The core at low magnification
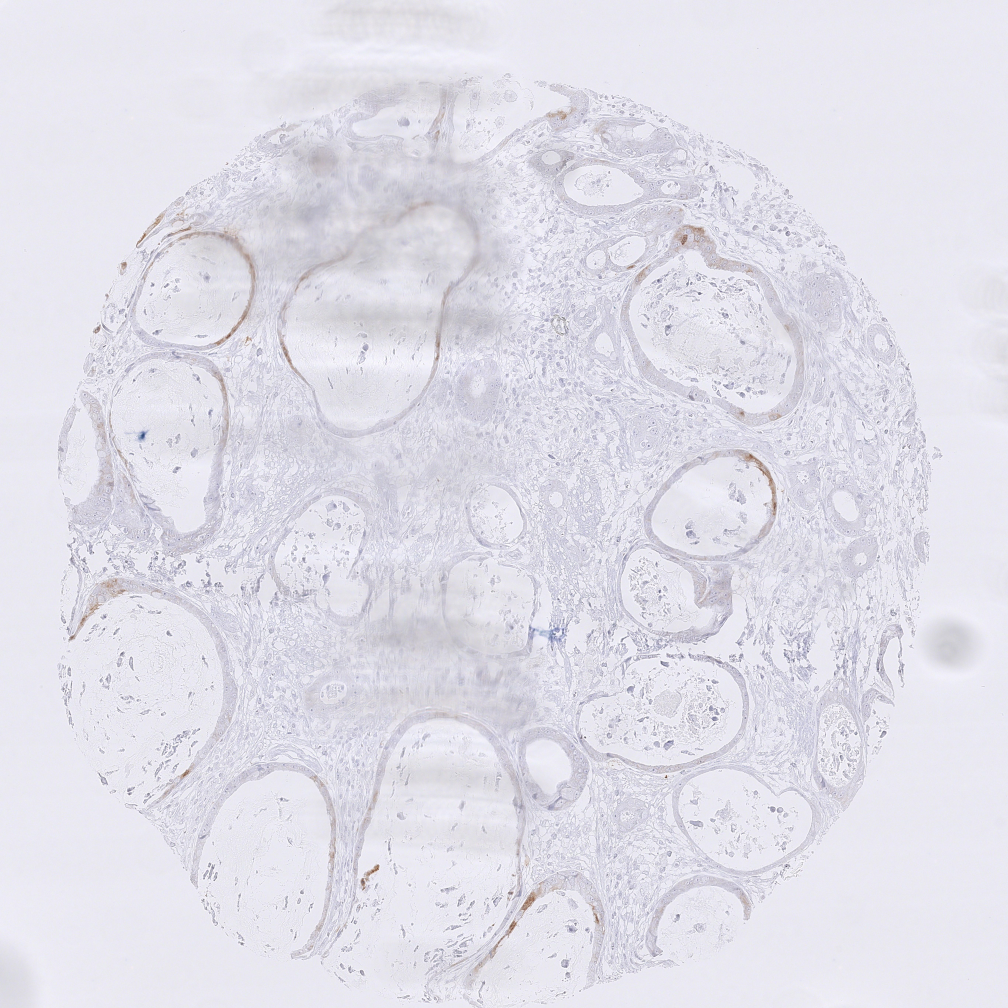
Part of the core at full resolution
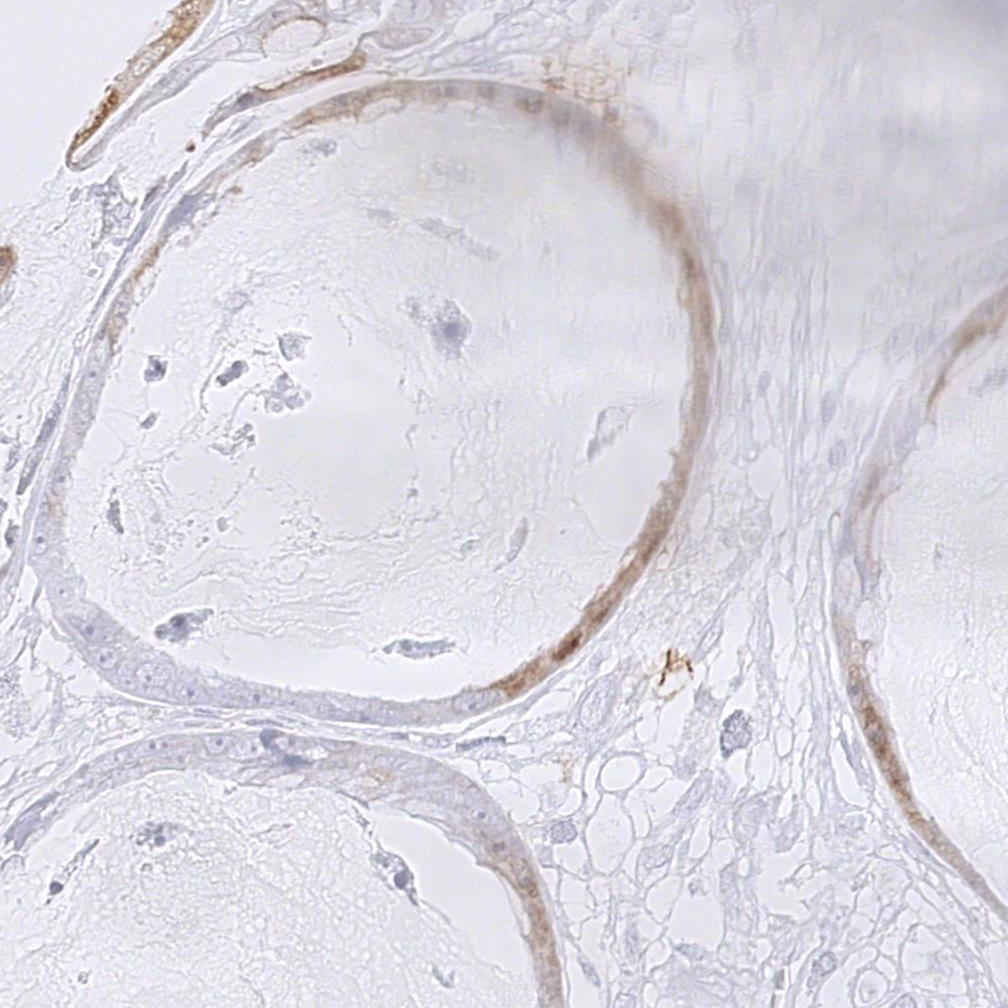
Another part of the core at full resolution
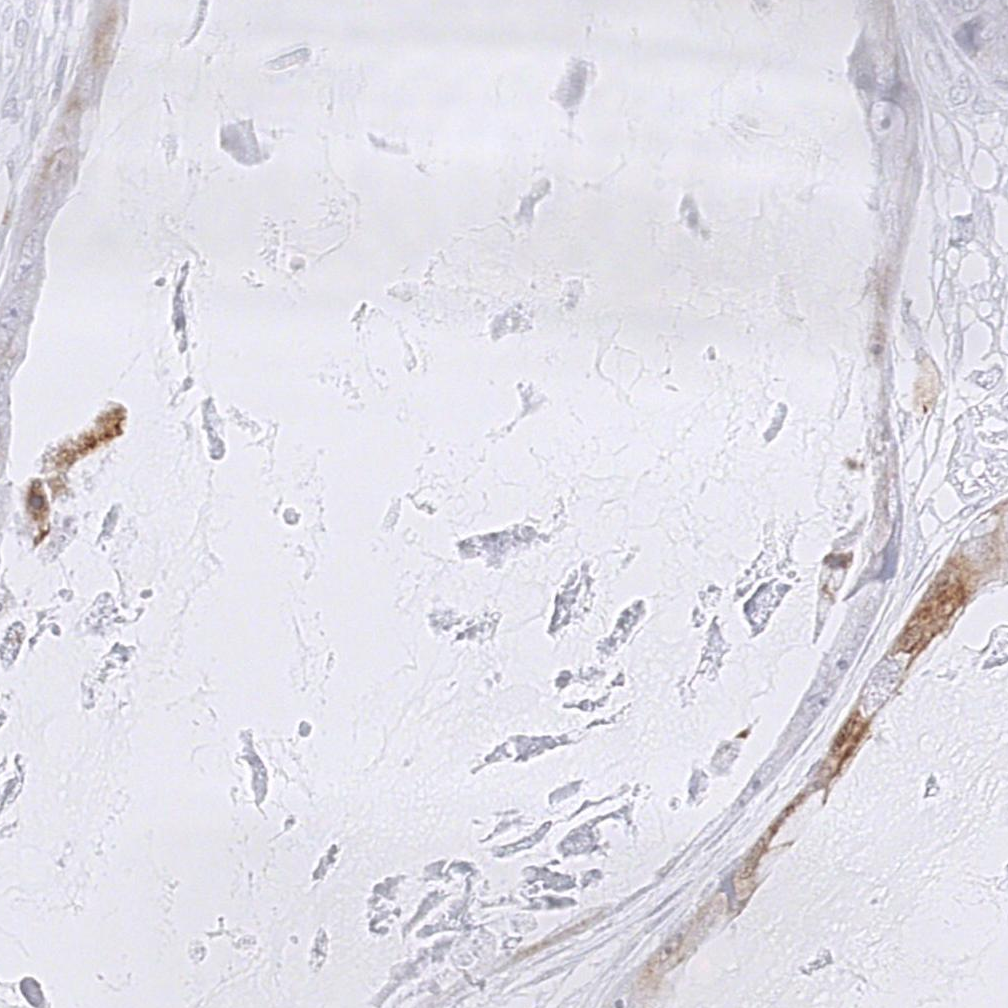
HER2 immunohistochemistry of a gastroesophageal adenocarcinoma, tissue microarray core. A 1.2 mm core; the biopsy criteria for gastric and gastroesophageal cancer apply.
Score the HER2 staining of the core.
HER2 score 0, negative.